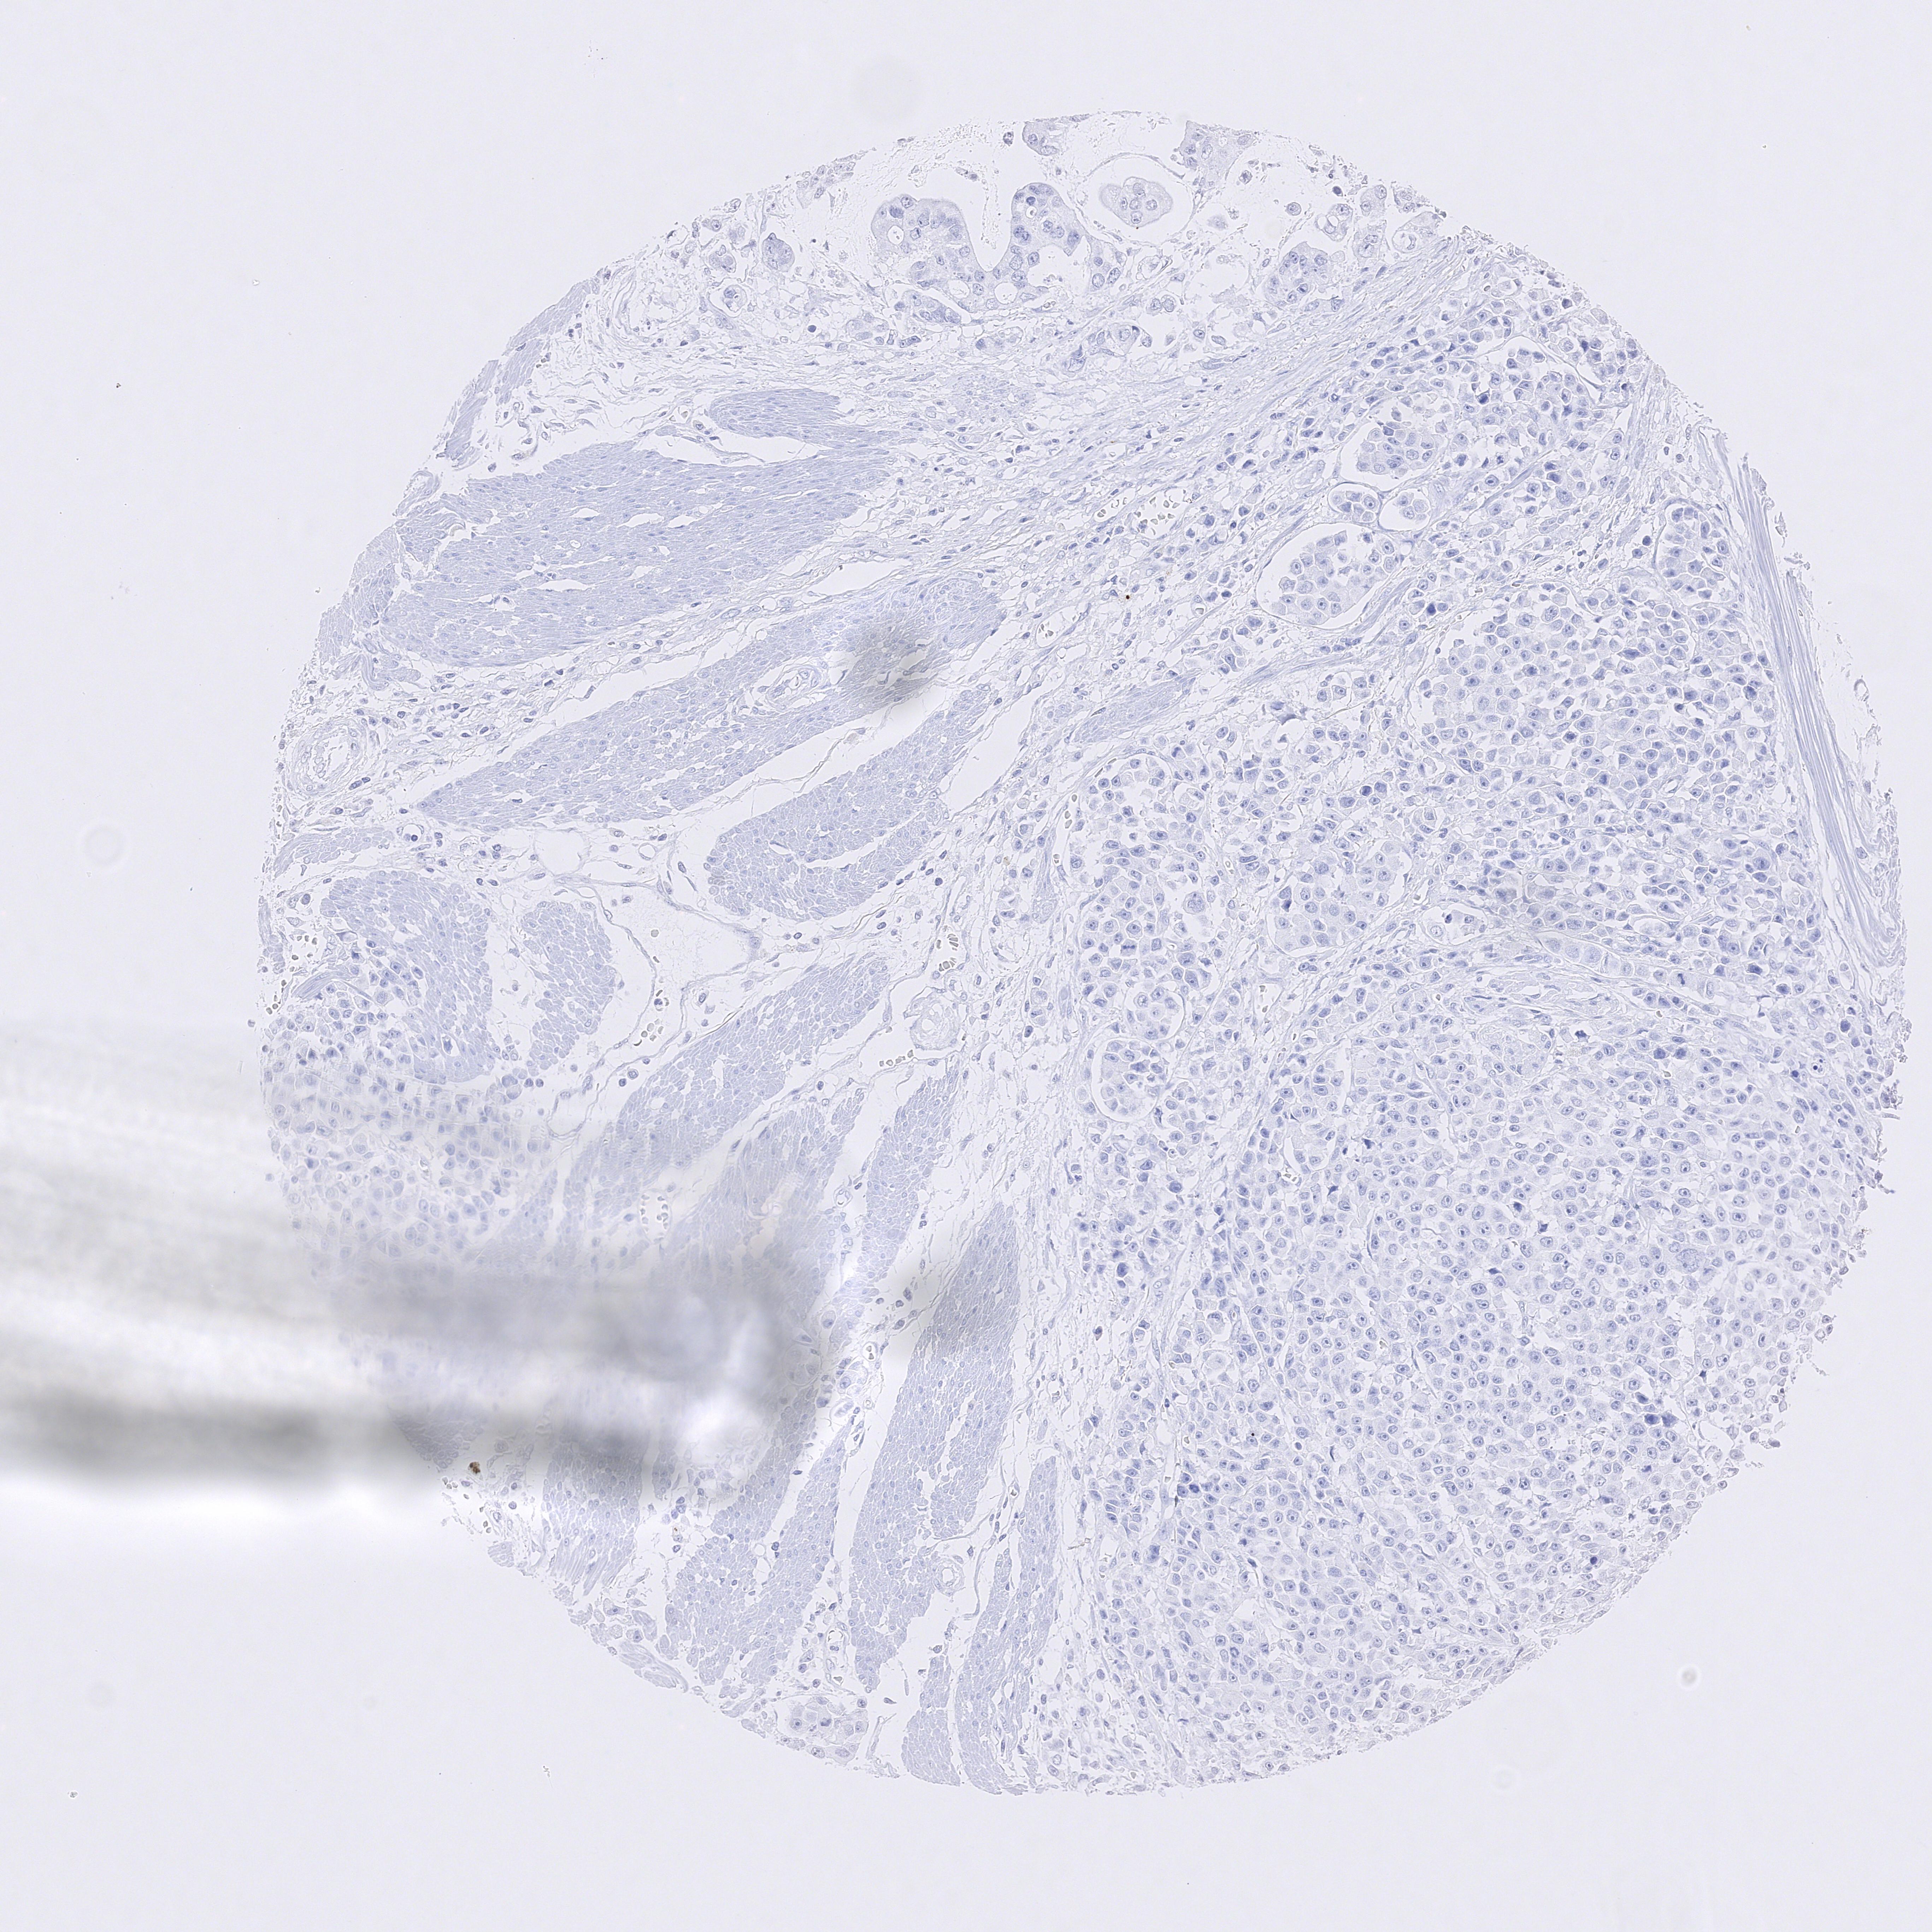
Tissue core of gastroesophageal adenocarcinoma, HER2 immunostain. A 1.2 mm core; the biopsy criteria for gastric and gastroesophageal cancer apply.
HER2 IHC score: 0
Interpretation: negative